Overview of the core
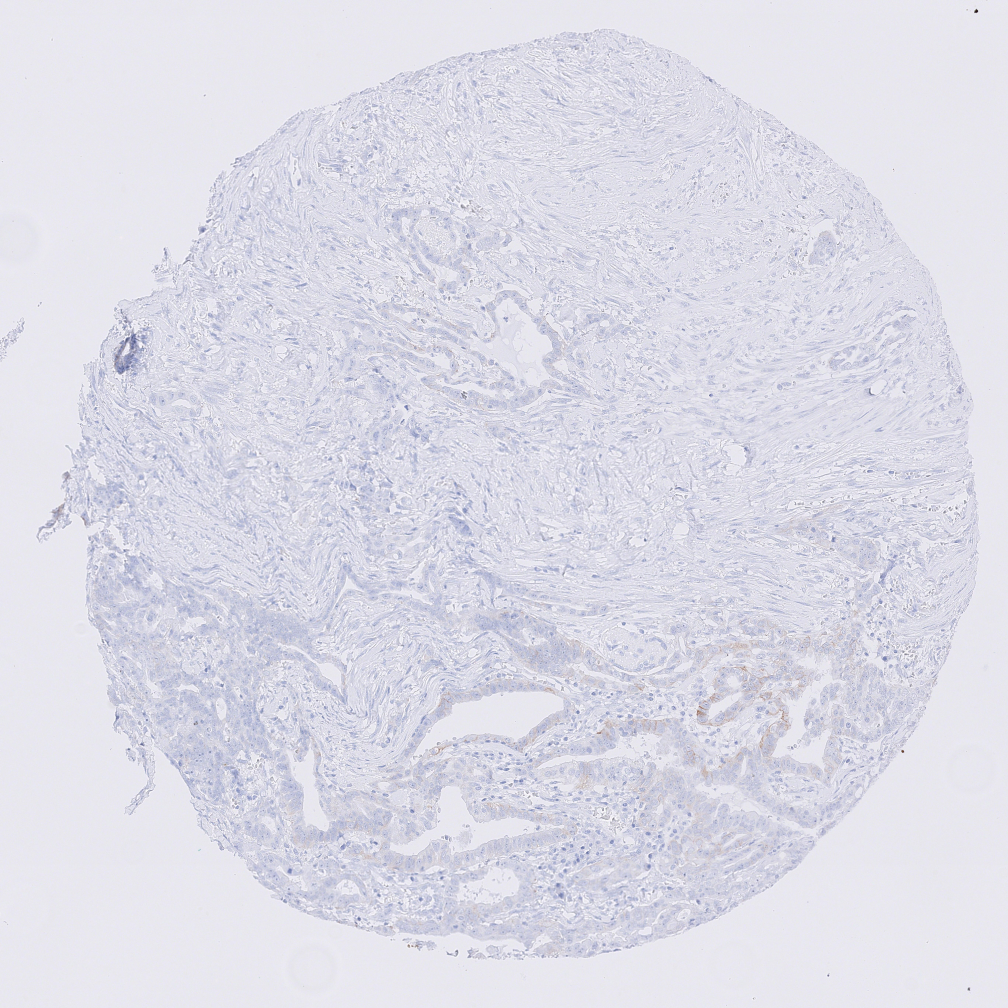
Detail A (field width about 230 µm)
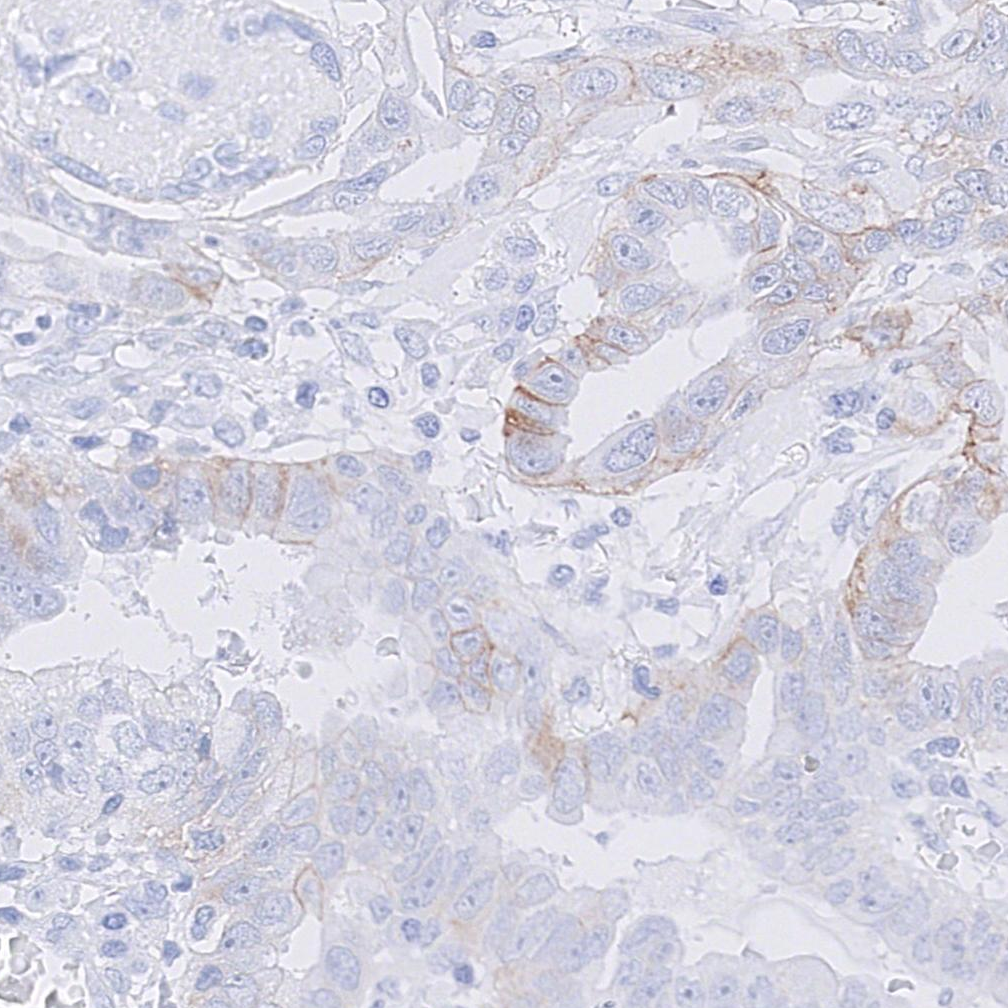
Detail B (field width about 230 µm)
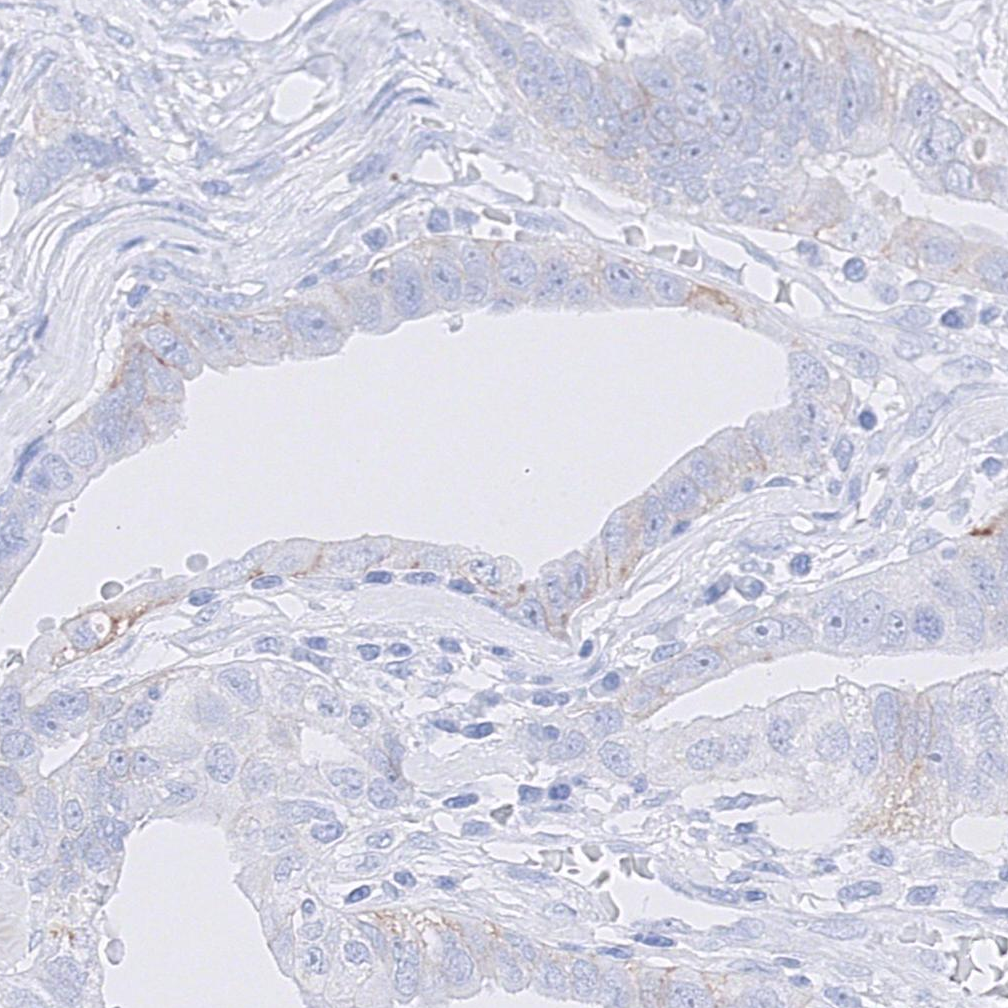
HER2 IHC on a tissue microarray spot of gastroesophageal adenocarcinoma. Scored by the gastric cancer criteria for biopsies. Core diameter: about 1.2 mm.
Equivocal for HER2 by immunohistochemistry (score 2+).
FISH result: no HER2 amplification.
IHC 2+ with this result gives a final HER2 status of negative.